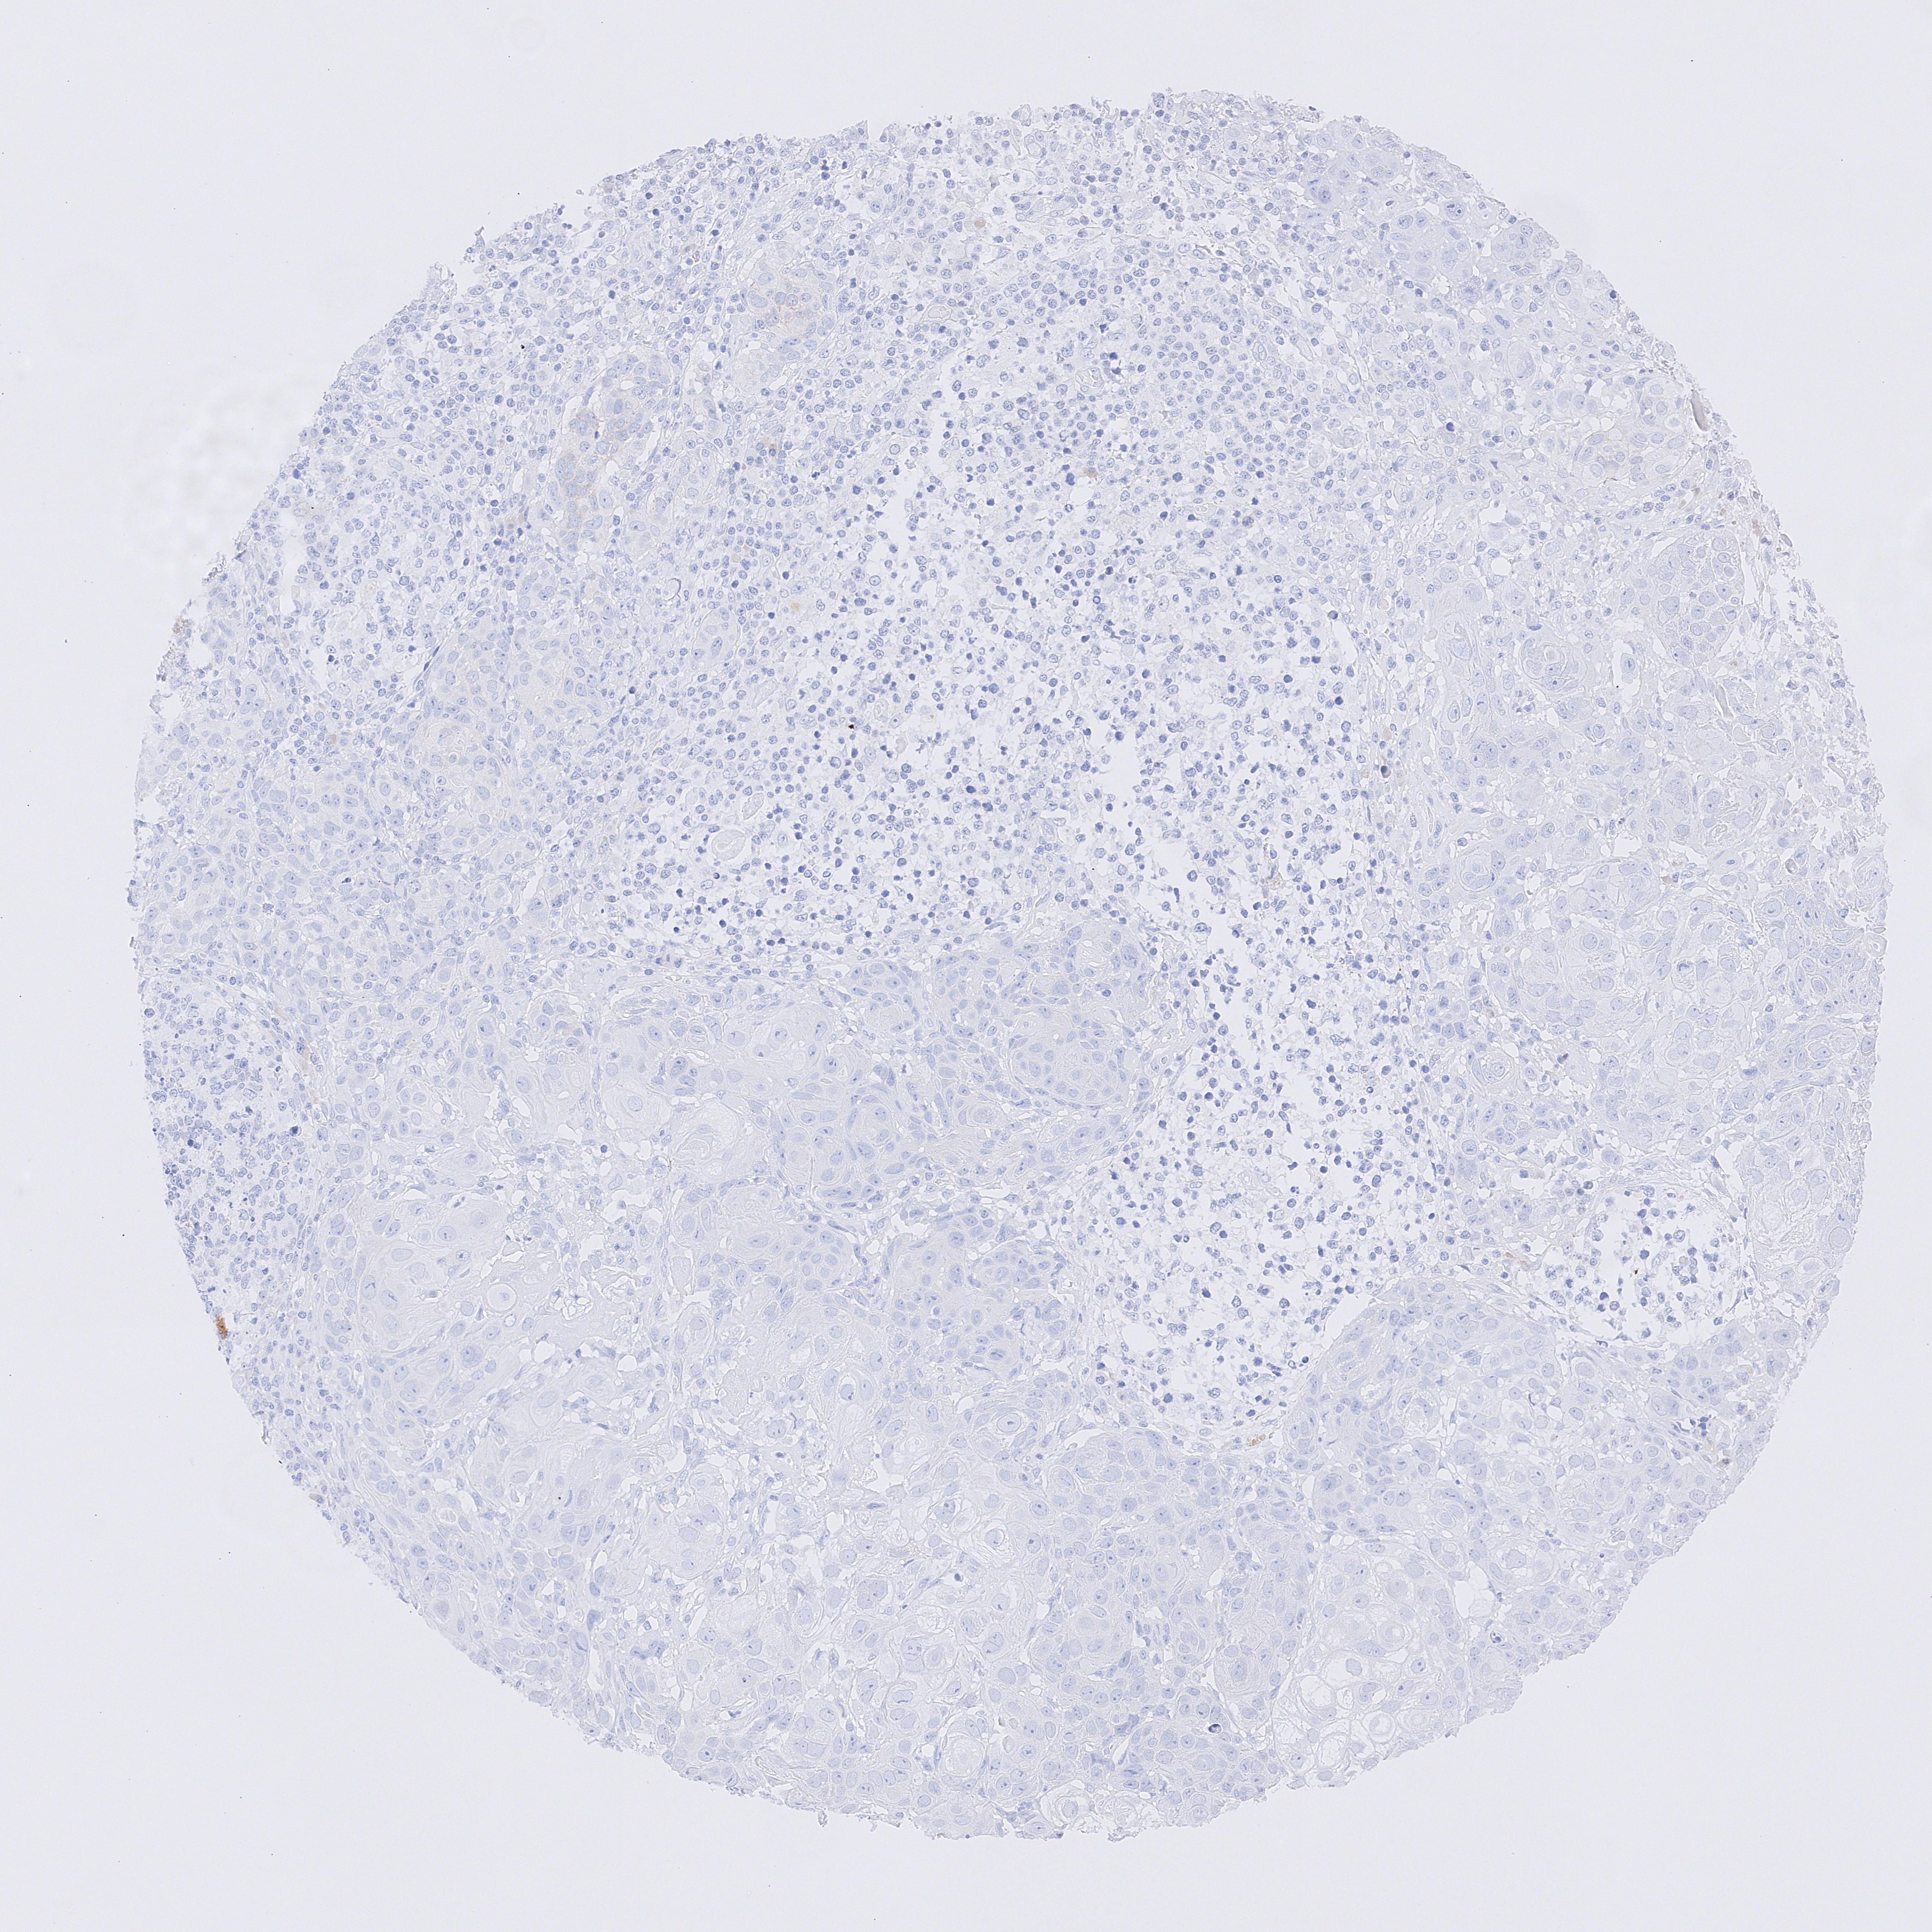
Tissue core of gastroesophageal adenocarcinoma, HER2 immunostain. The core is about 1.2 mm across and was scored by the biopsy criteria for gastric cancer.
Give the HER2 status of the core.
HER2 status: negative.